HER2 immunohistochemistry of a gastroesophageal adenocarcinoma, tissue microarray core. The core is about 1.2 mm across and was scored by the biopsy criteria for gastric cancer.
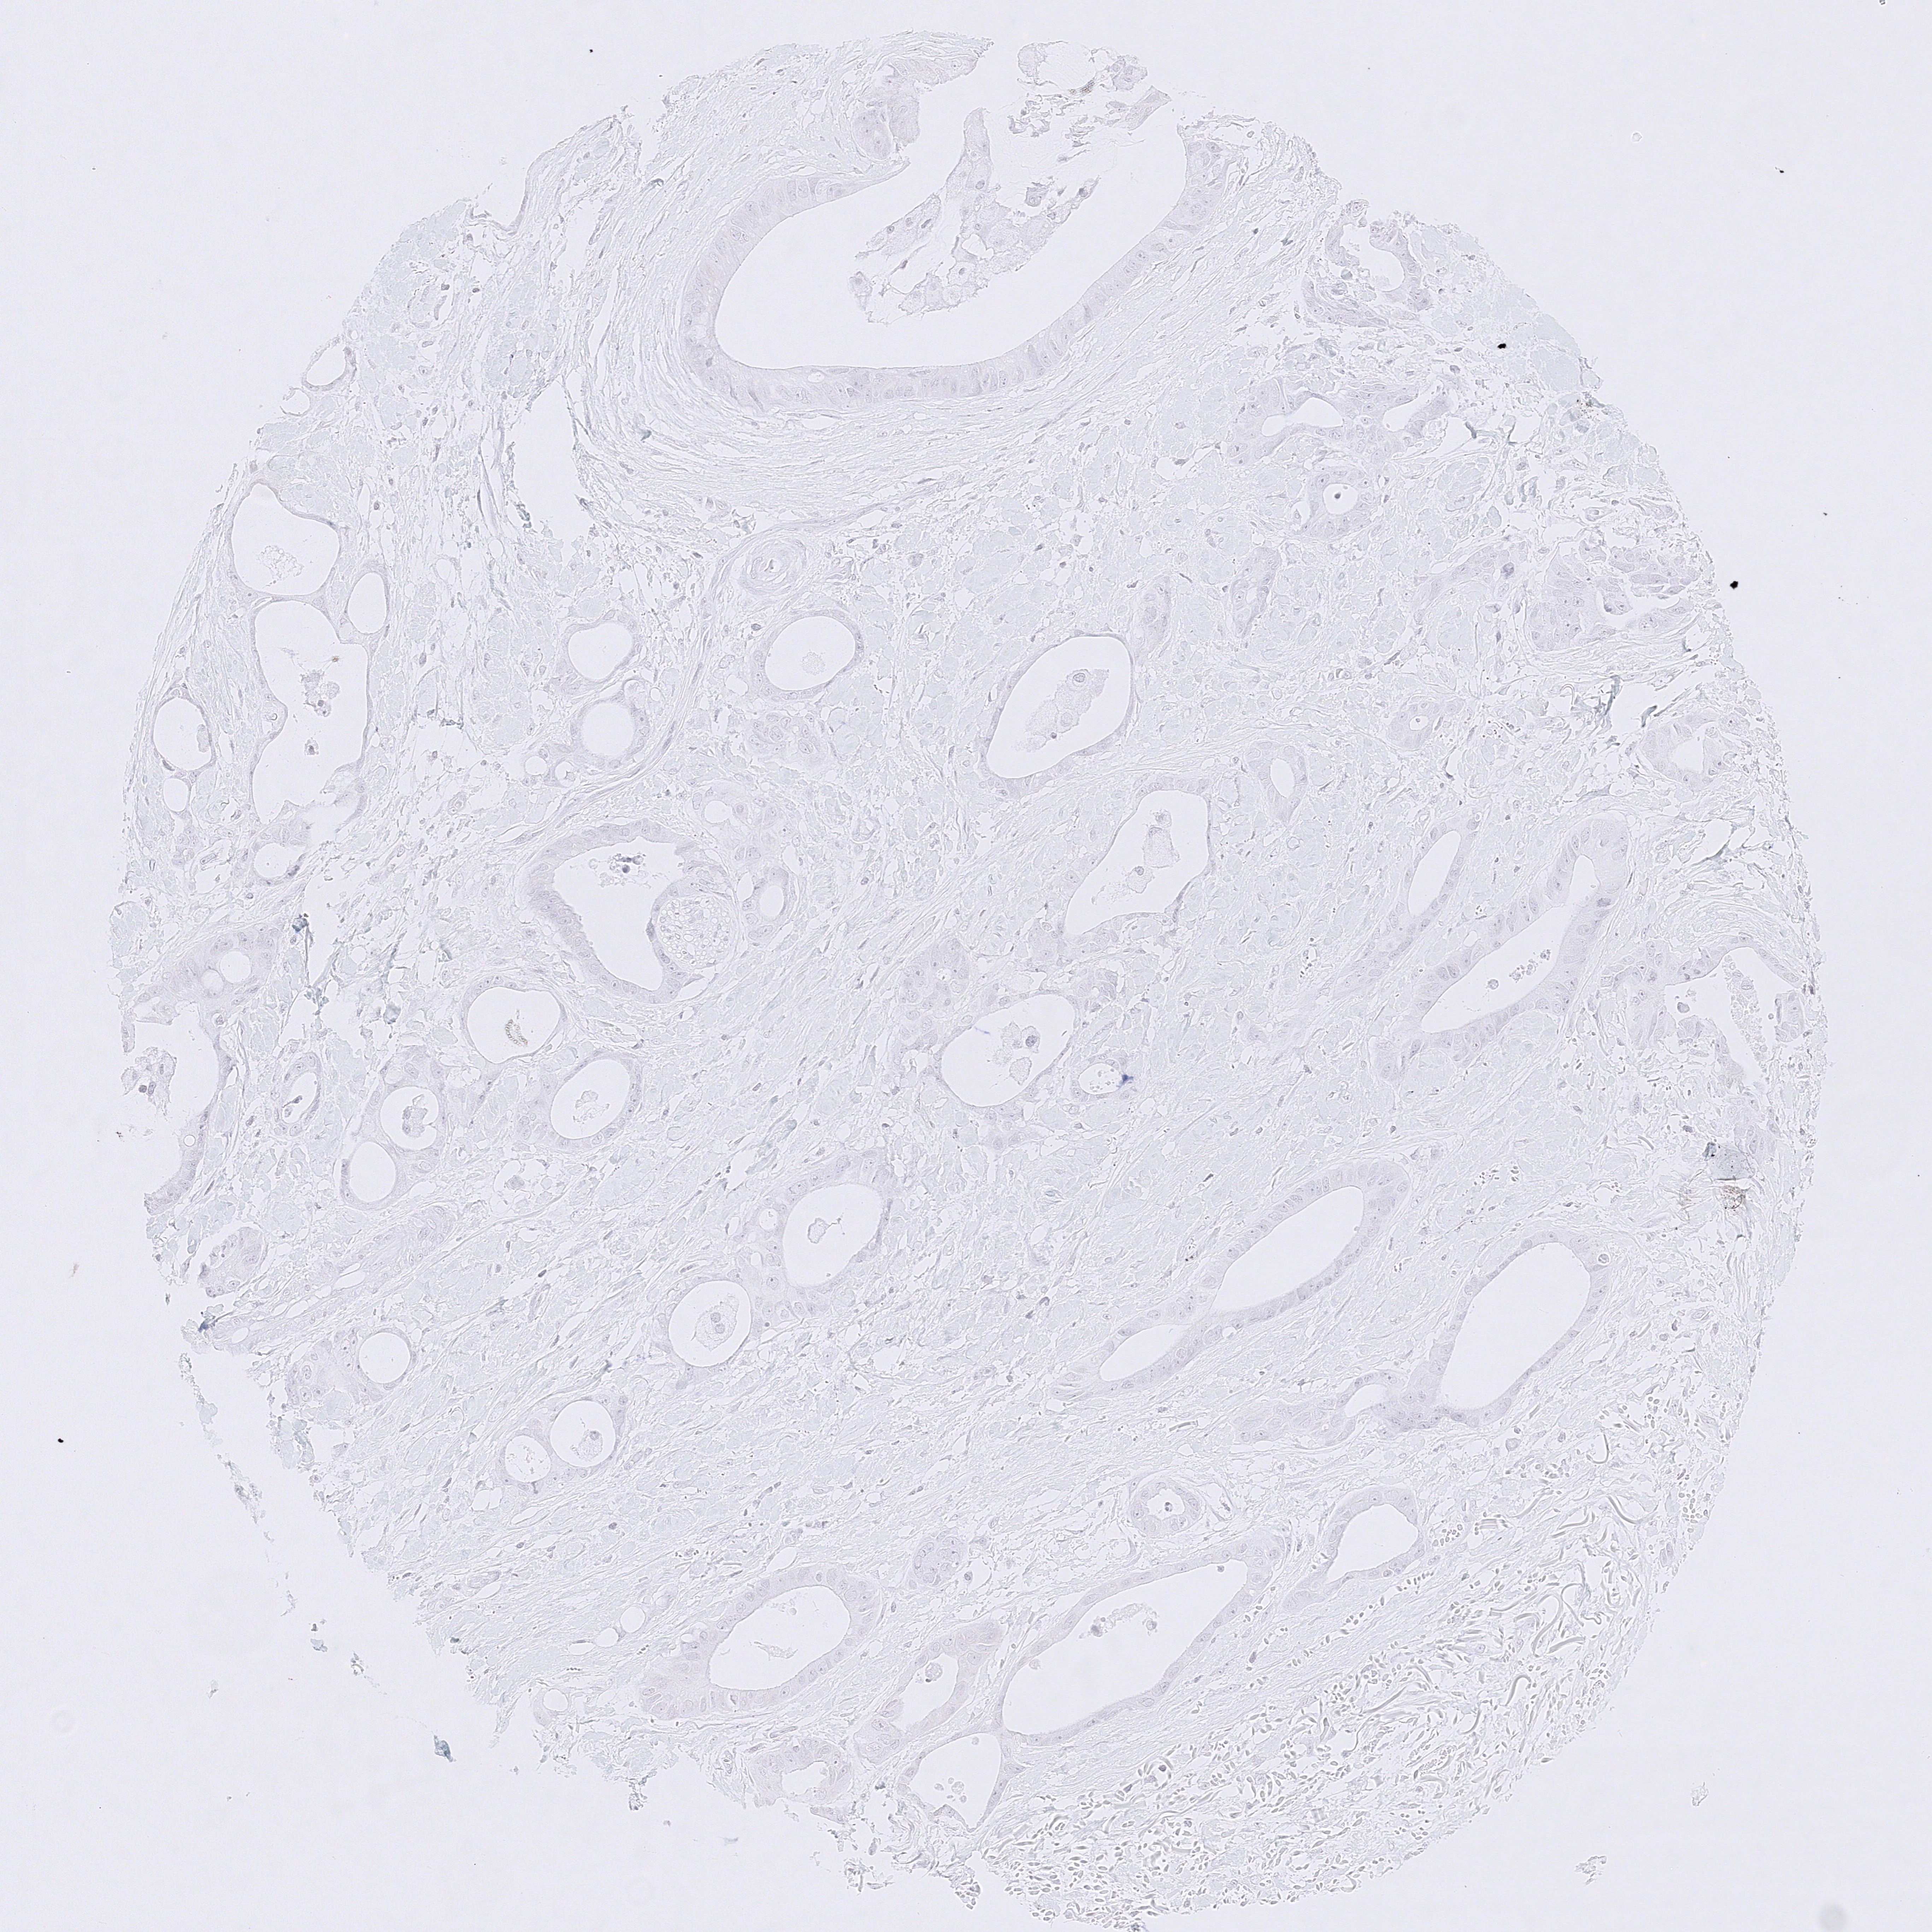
{"her2_ihc_score": "0", "interpretation": "negative"}